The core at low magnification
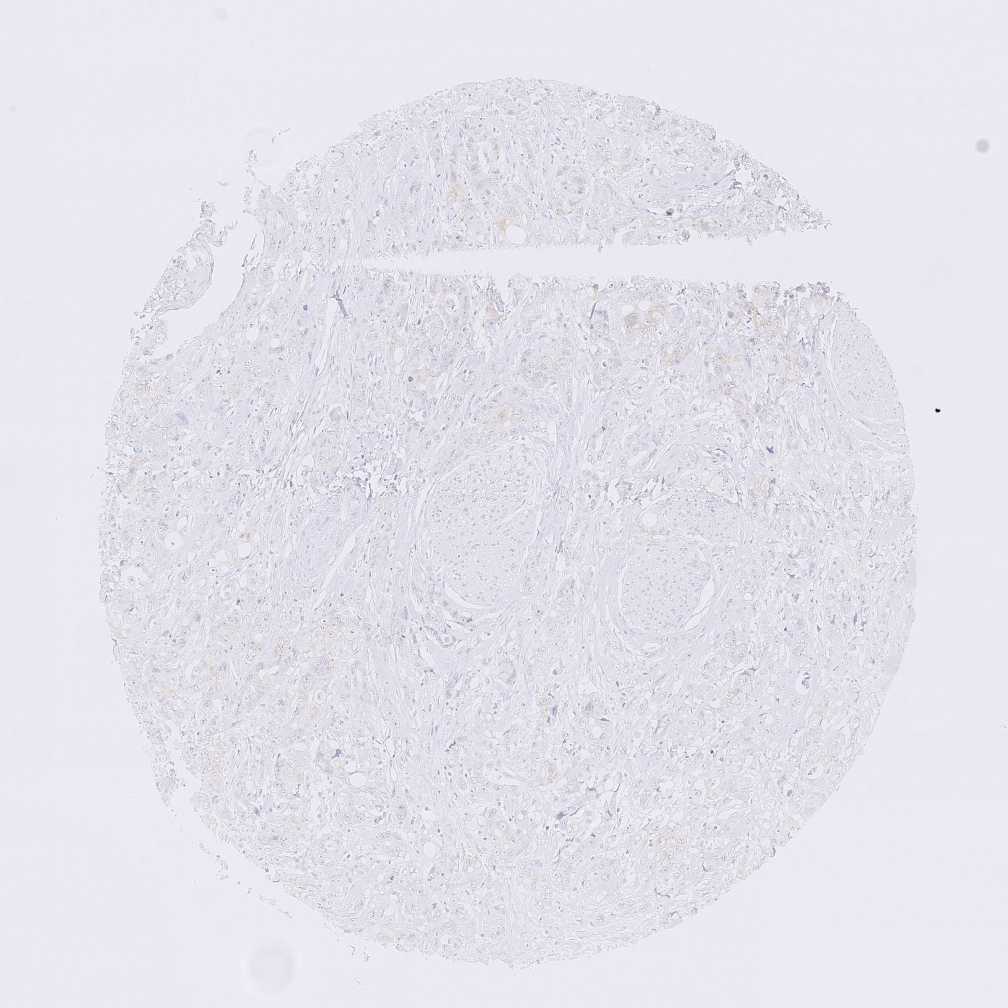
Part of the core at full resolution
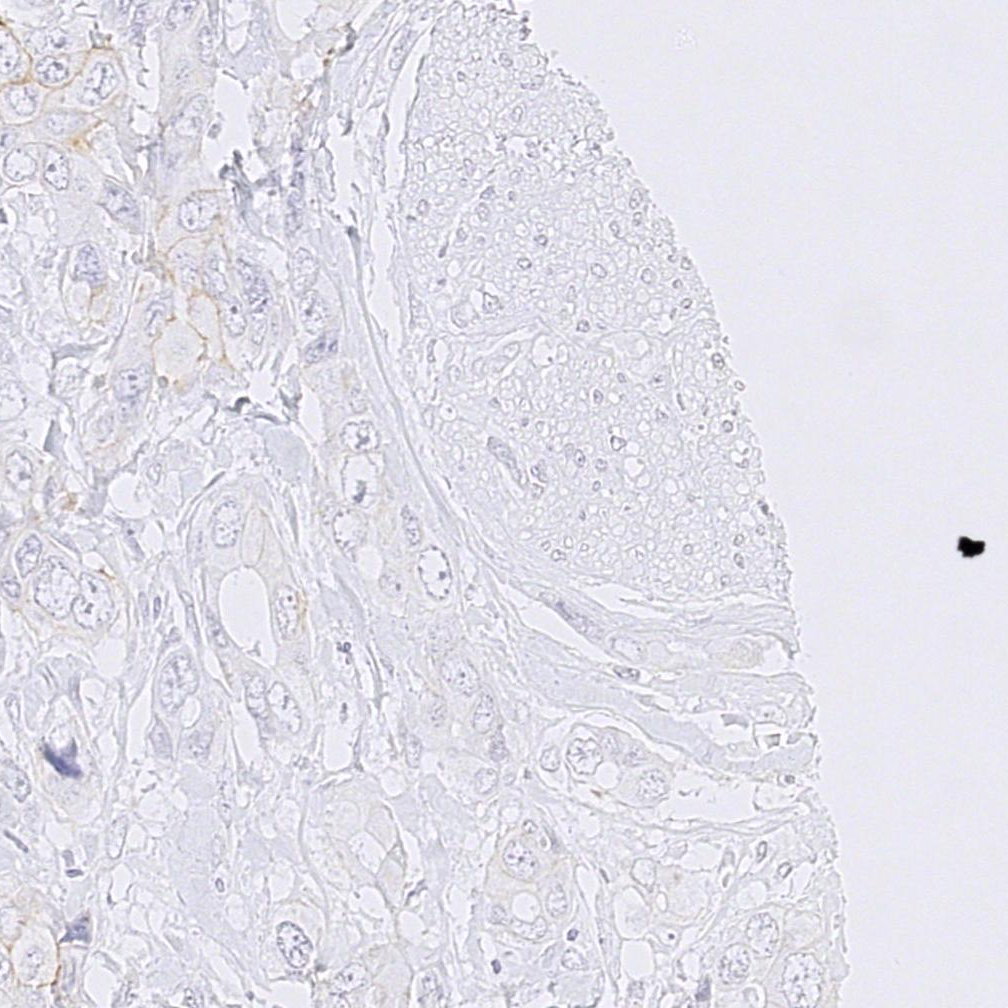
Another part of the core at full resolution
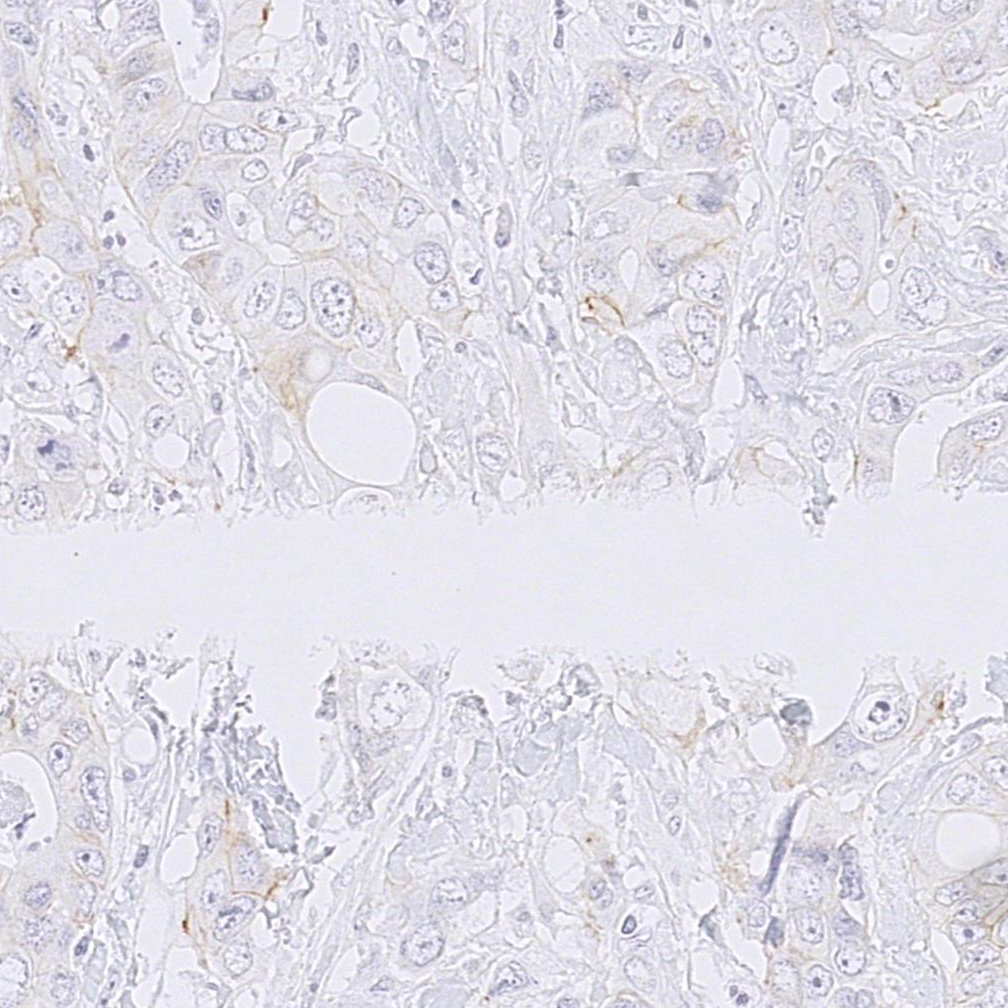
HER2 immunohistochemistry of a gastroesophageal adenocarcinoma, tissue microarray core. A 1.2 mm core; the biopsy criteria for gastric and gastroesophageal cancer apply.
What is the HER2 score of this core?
HER2 score: 0 (negative).